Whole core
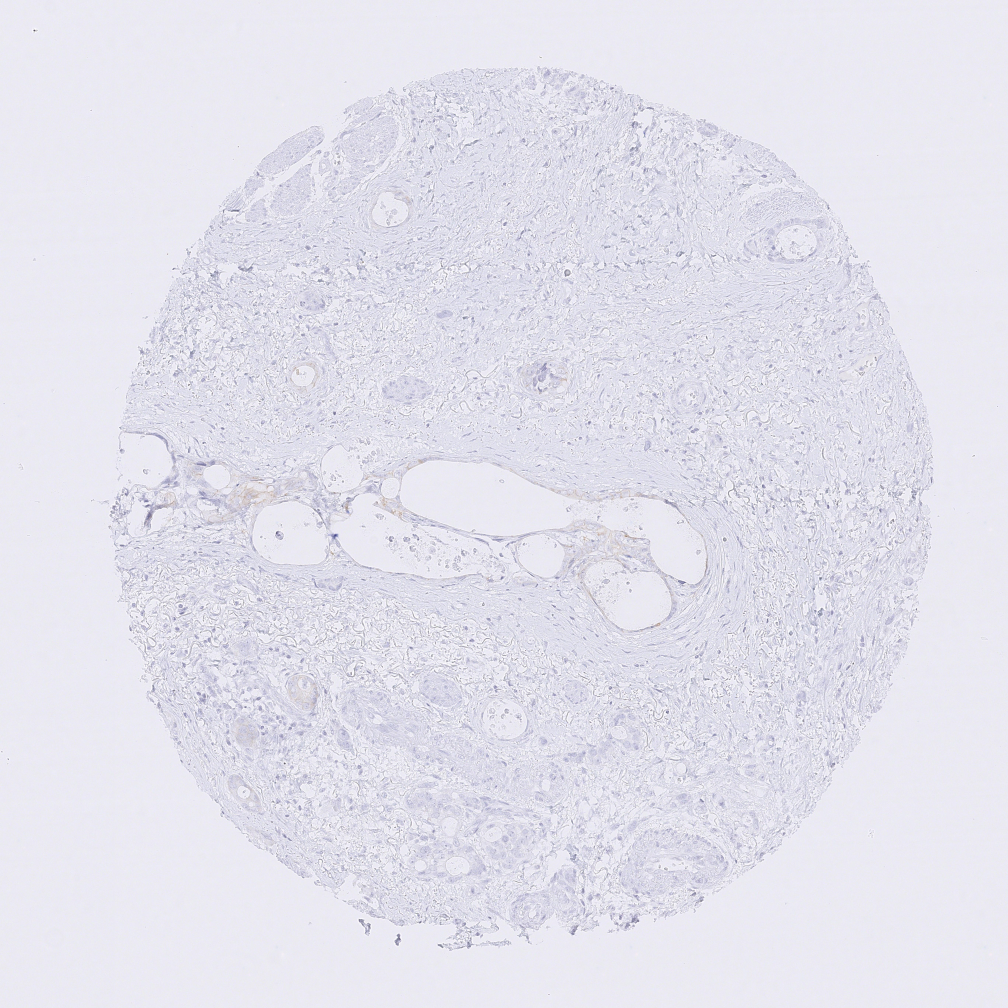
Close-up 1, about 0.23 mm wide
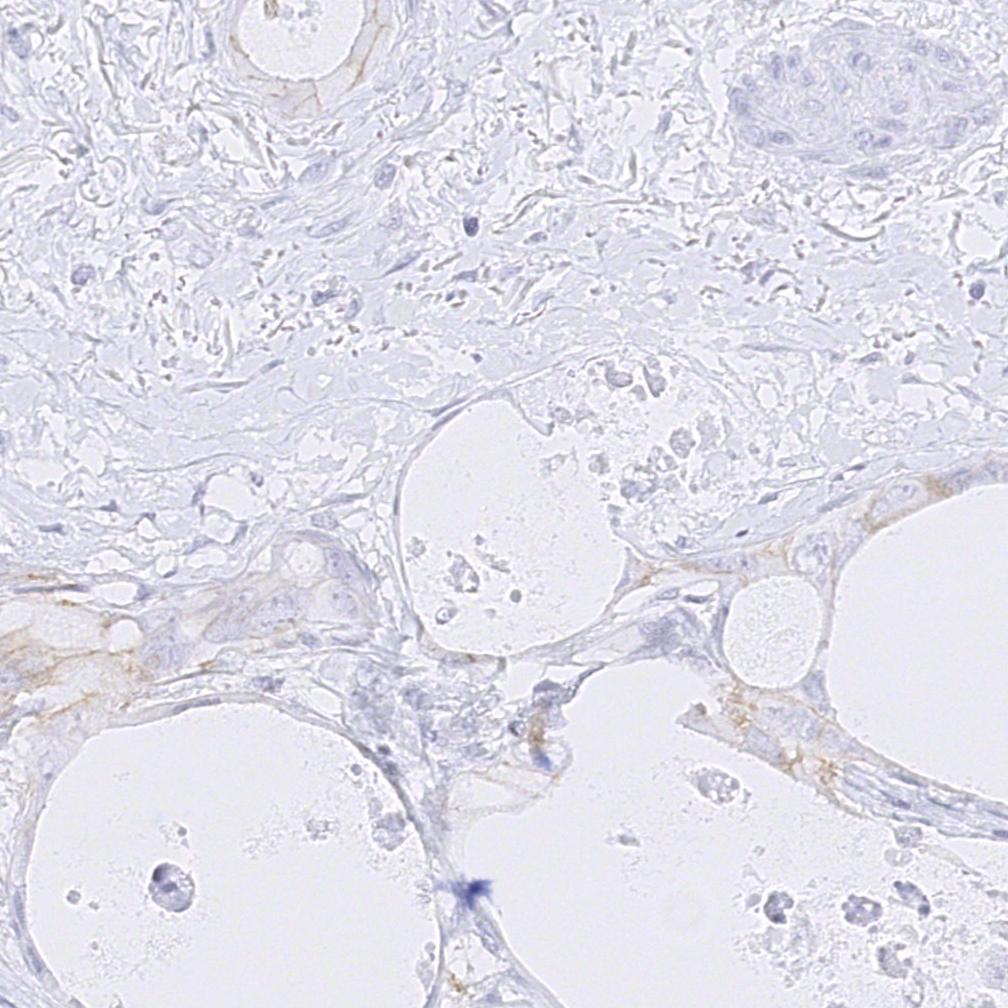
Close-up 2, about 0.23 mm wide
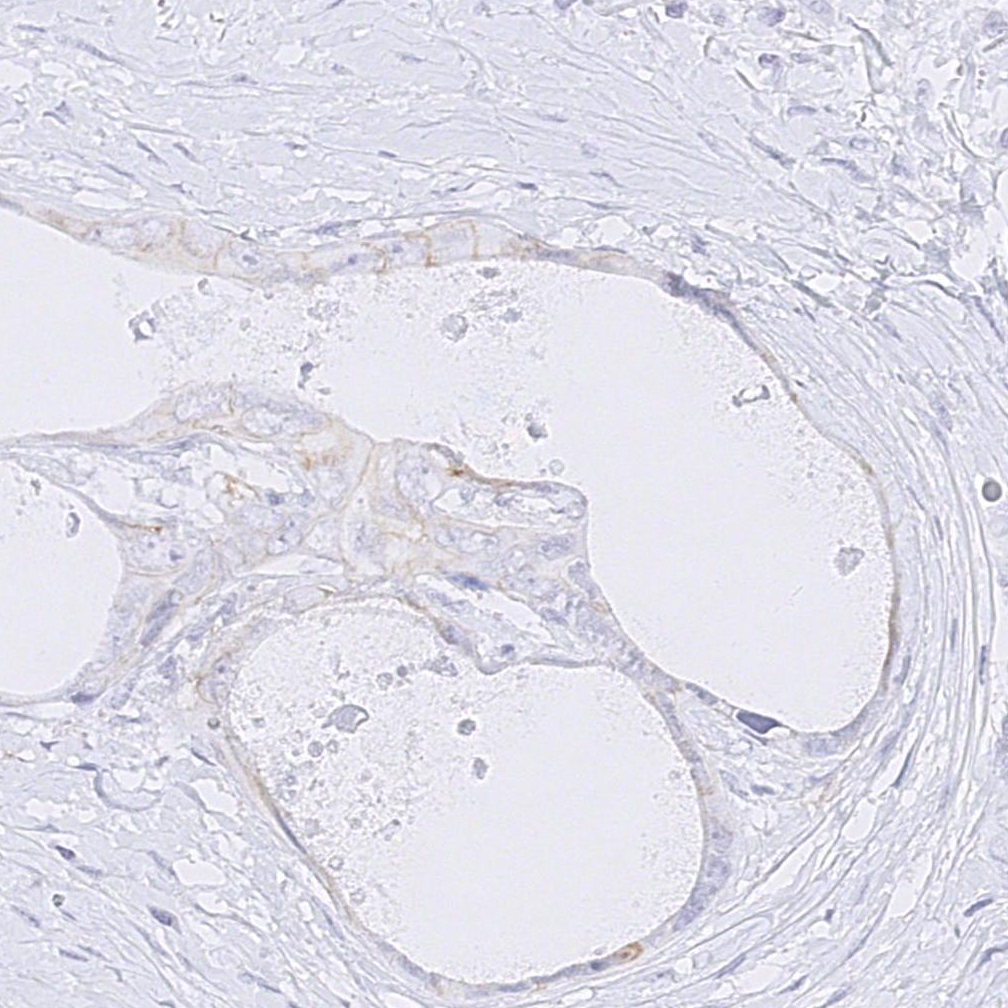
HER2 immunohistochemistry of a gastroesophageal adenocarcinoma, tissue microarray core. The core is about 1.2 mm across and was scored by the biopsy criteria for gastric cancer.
Negative for HER2 by immunohistochemistry (score 0).